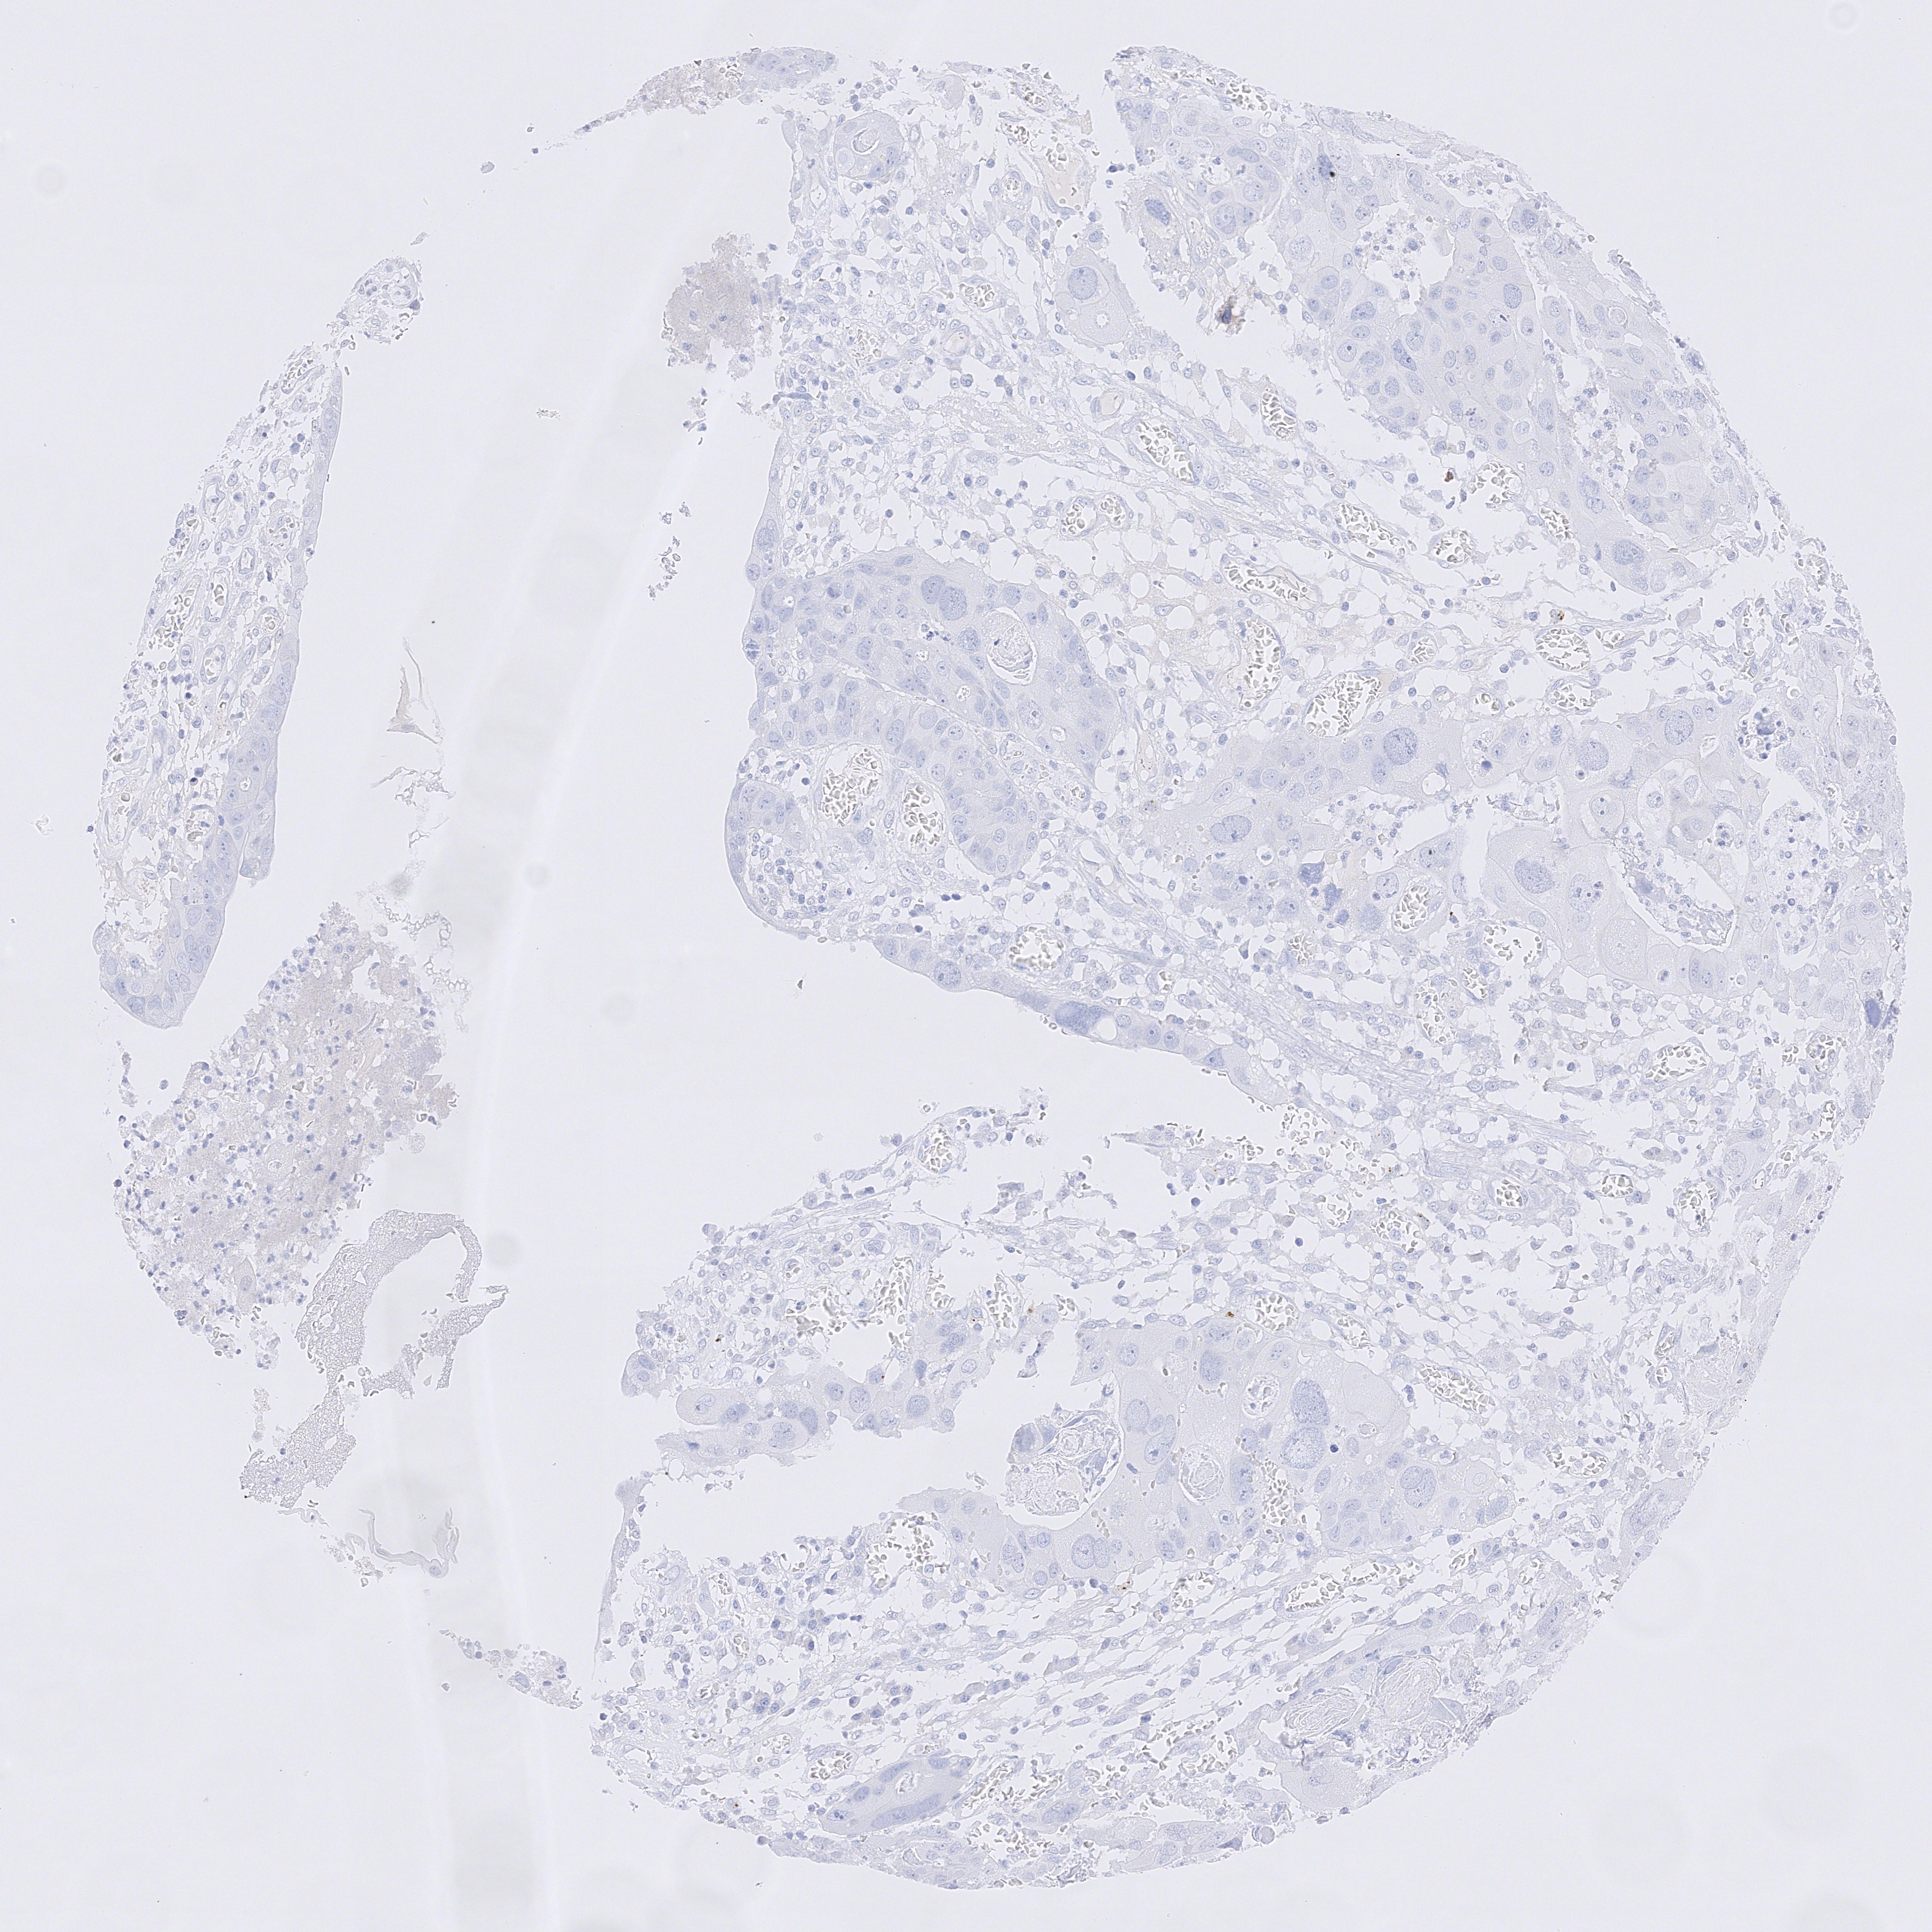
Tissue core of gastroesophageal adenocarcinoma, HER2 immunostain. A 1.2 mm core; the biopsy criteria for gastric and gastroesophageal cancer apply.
HER2 status: negative